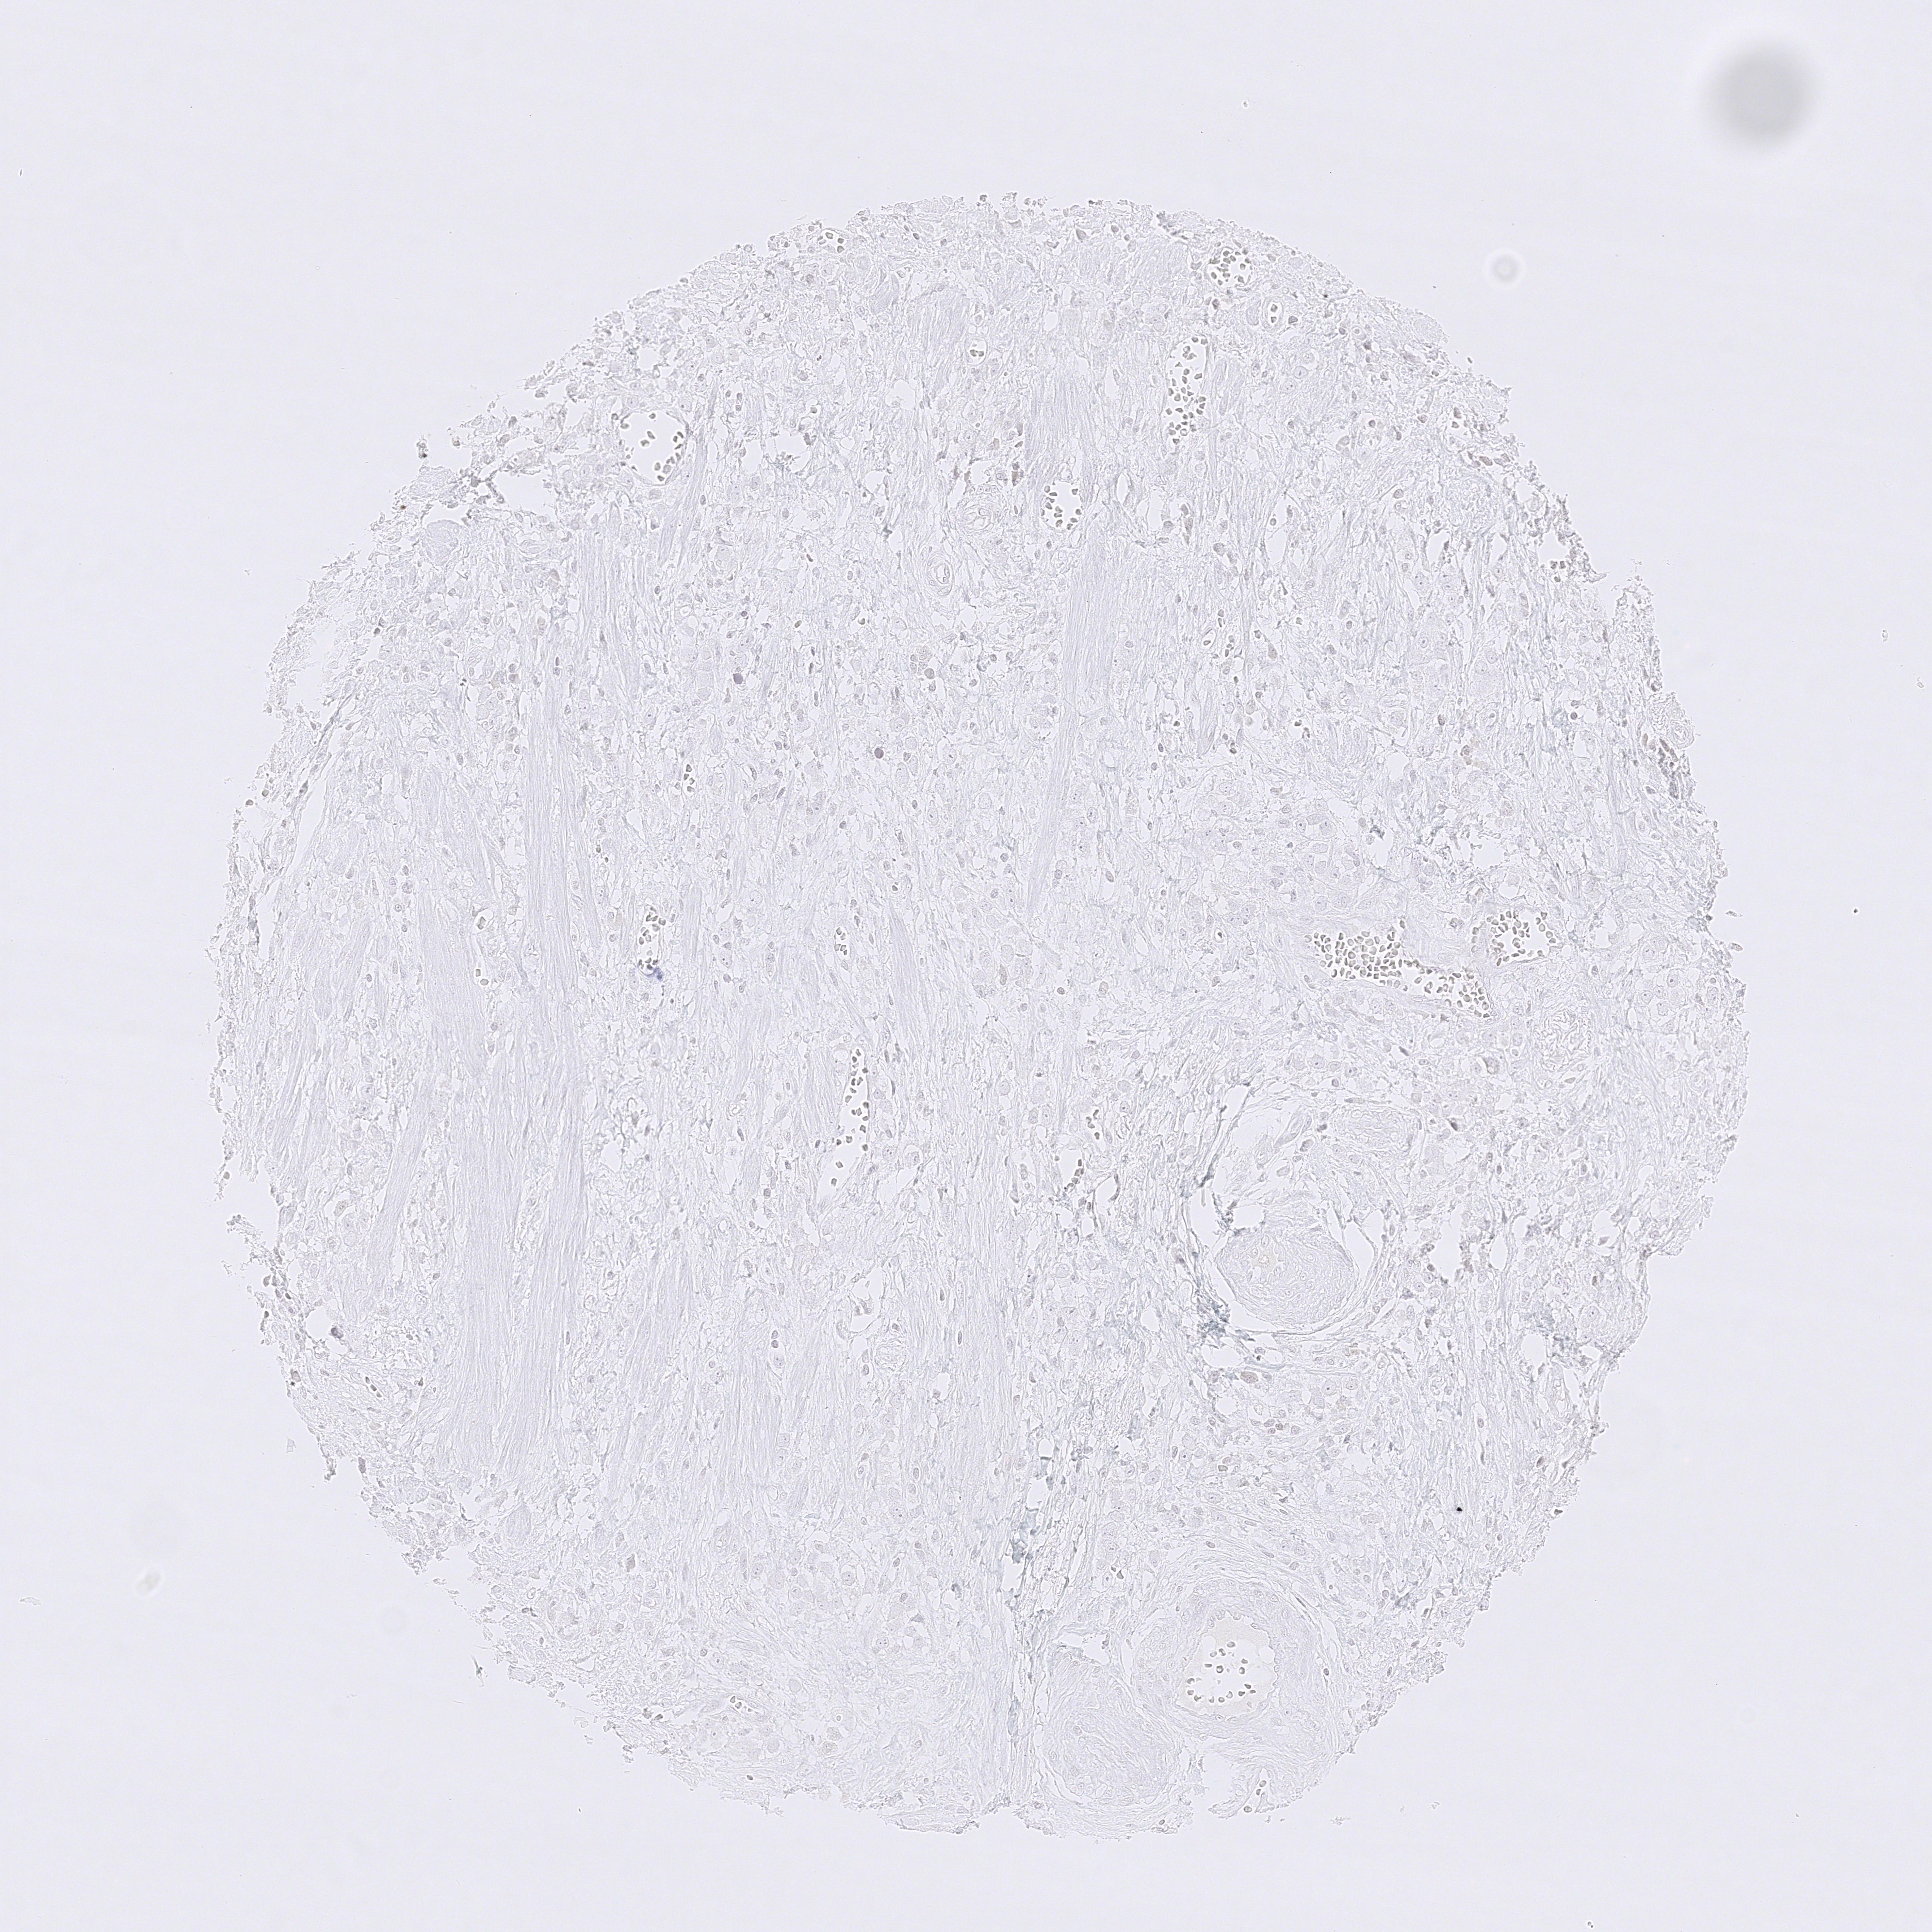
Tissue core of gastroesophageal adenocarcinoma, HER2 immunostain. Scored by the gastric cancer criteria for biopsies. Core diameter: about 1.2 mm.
HER2 IHC score: 0, negative. This score means no membrane staining, or staining in fewer than 5 tumor cells.